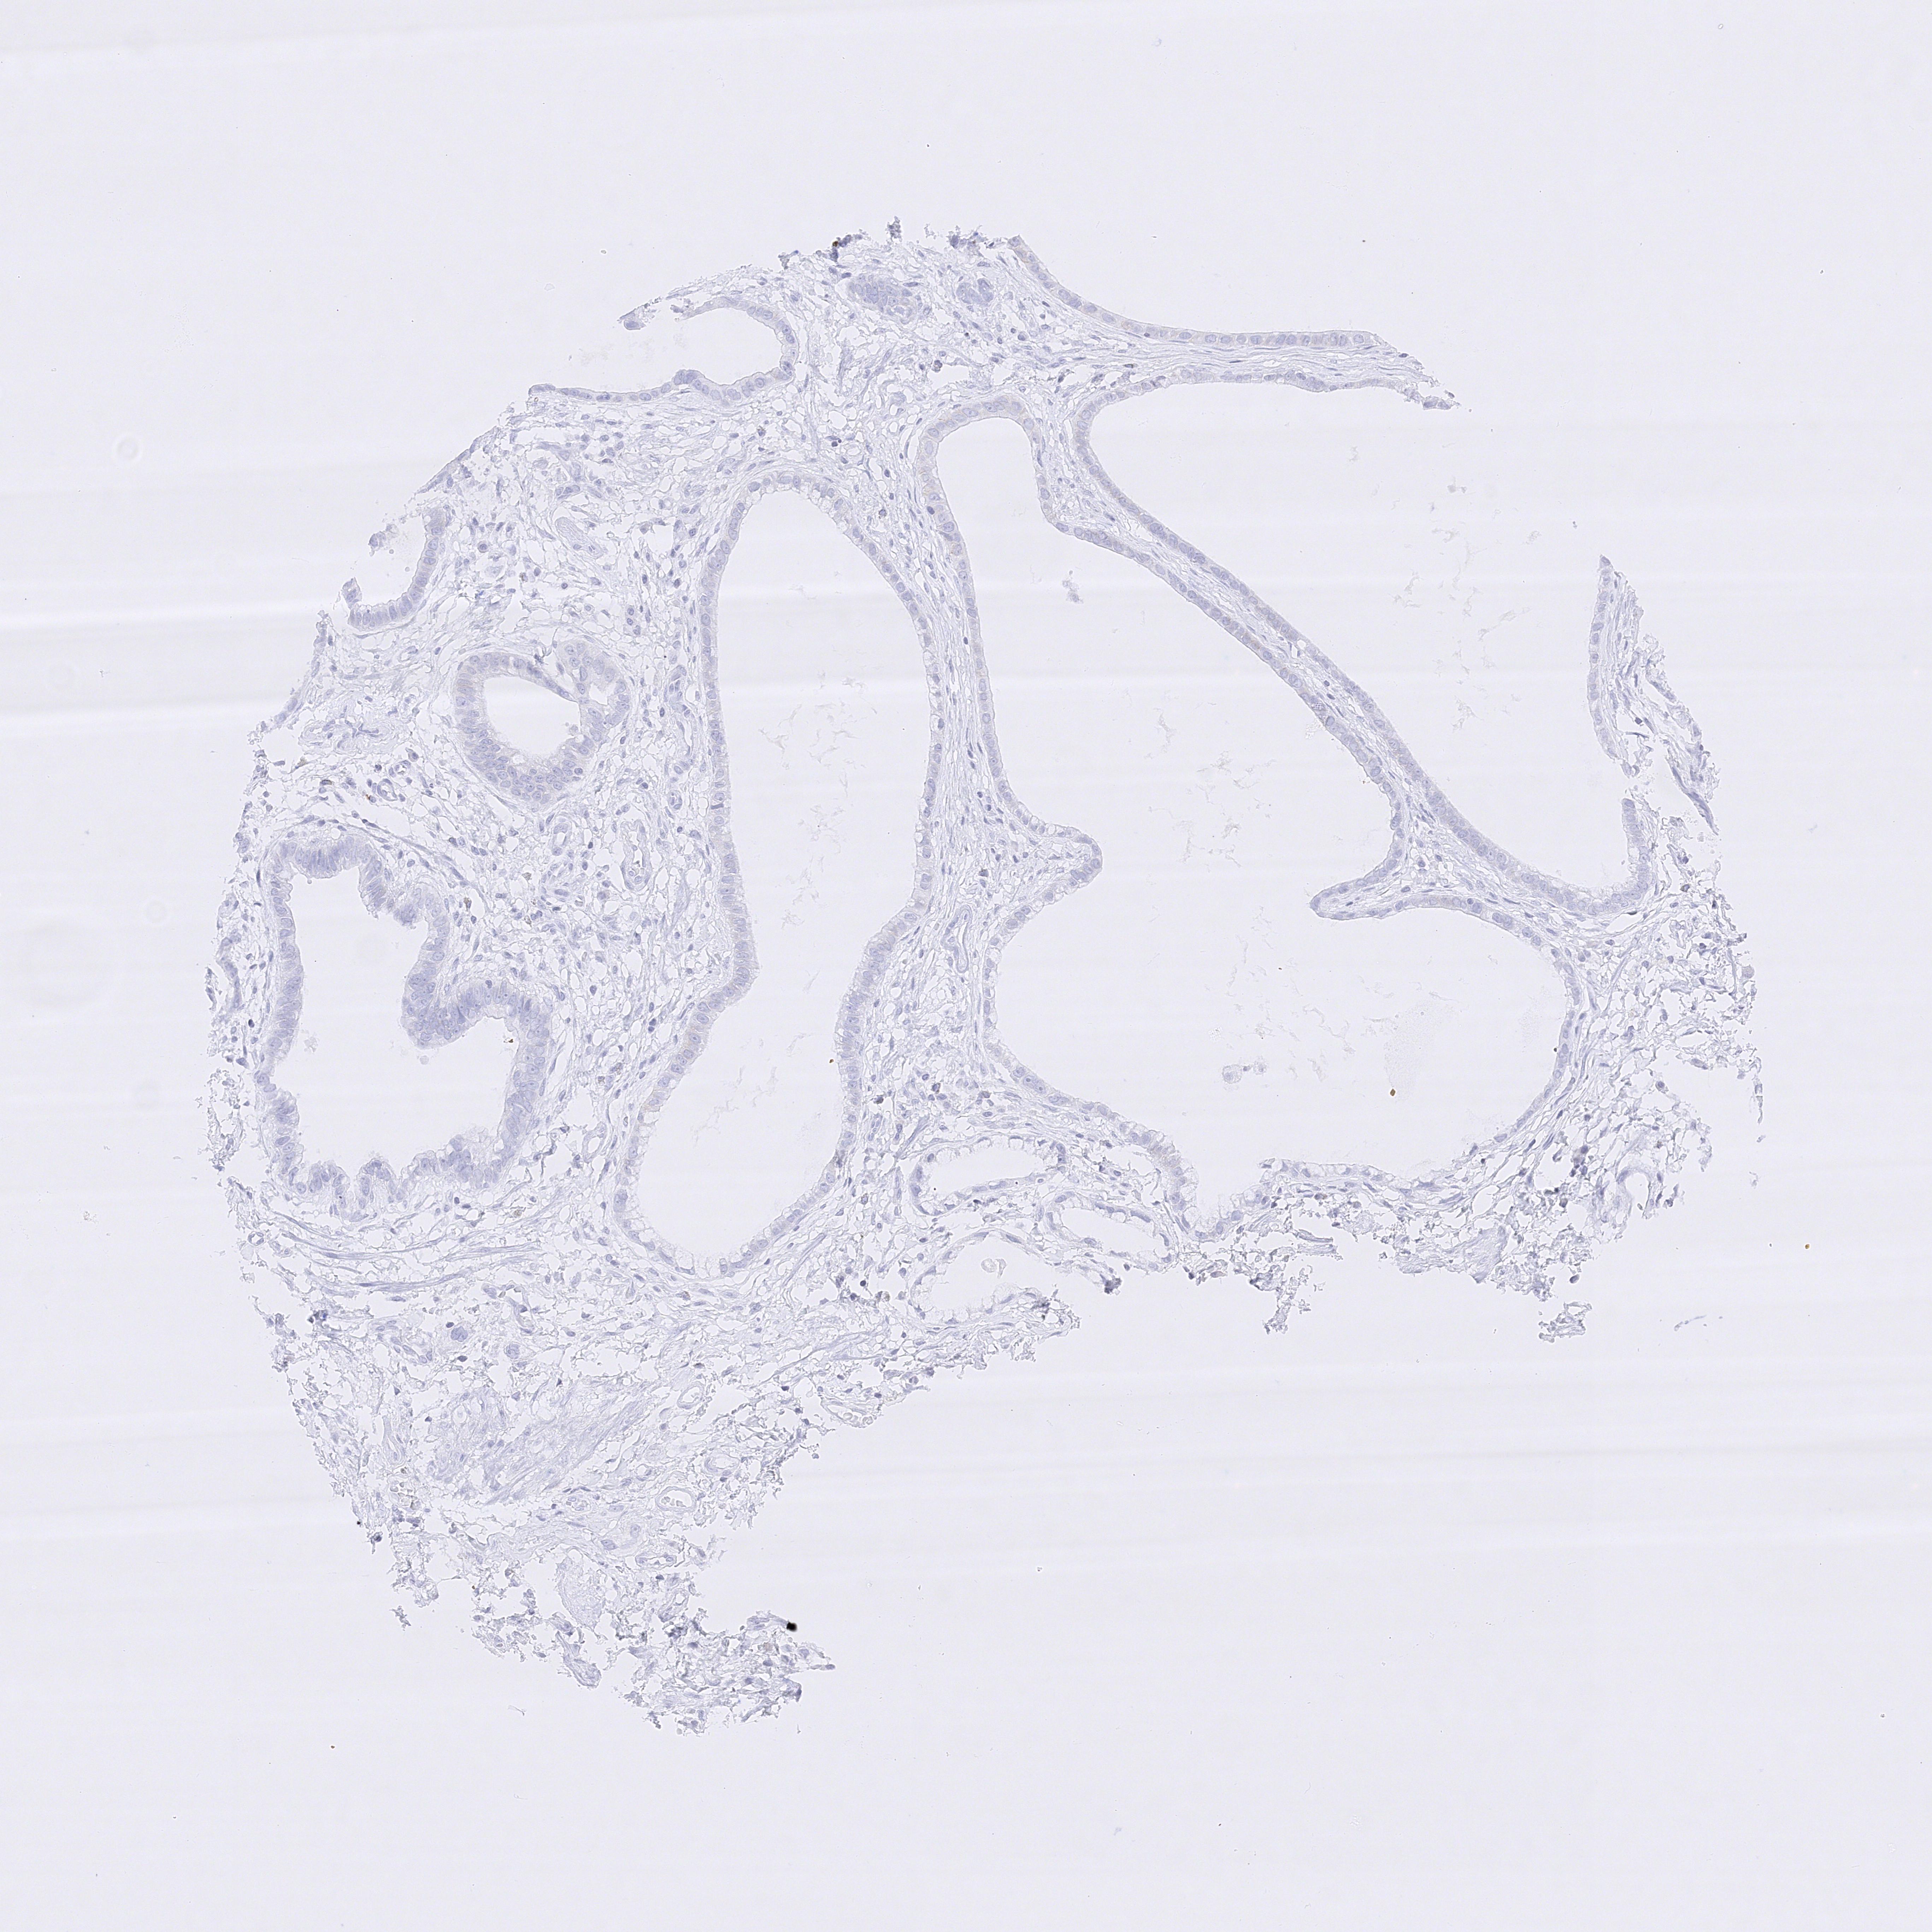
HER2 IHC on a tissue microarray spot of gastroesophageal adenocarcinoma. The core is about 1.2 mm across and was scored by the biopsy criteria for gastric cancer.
HER2 score: 0
Interpretation: negative